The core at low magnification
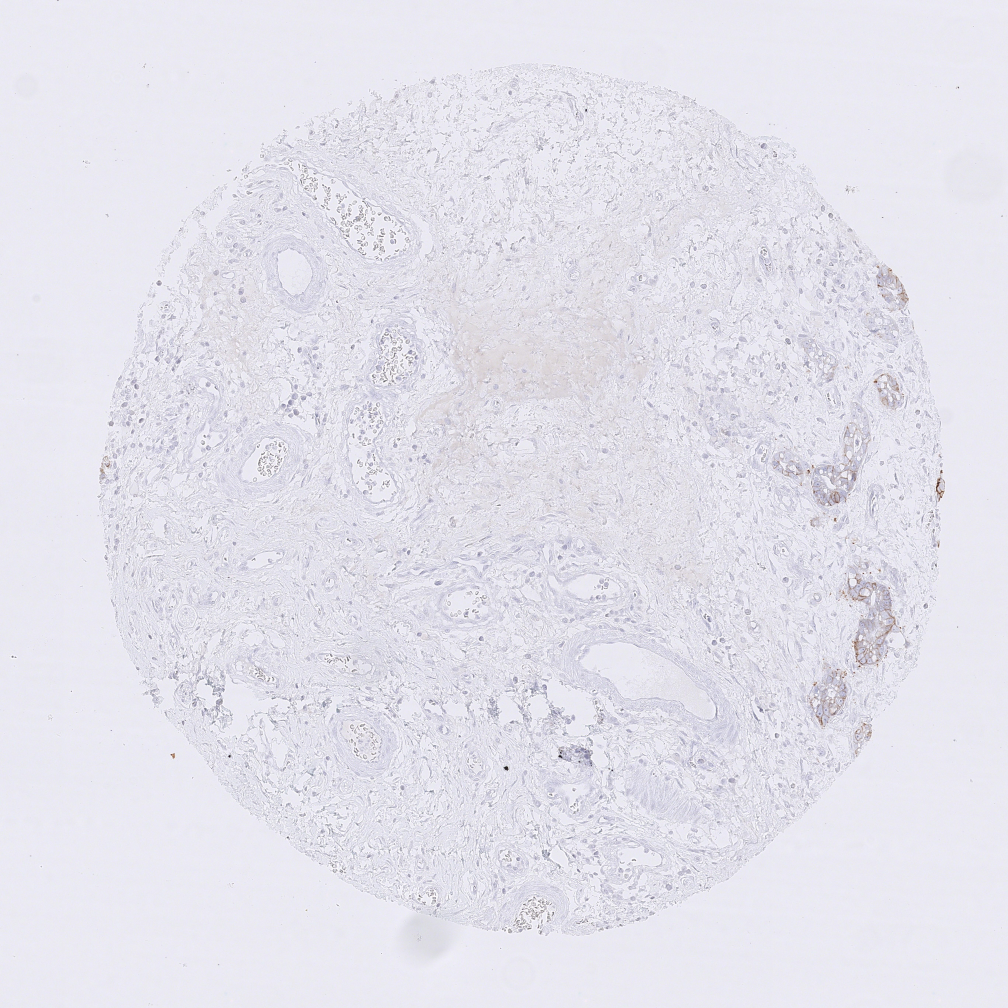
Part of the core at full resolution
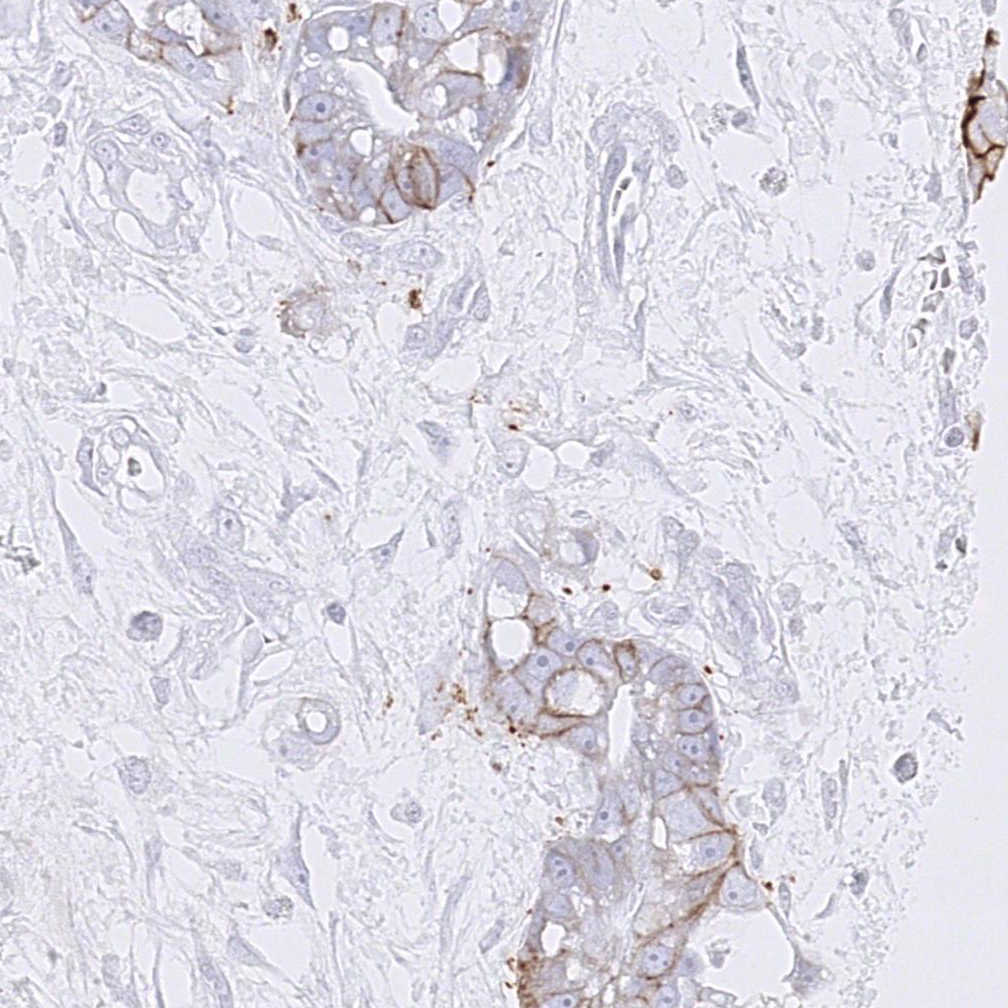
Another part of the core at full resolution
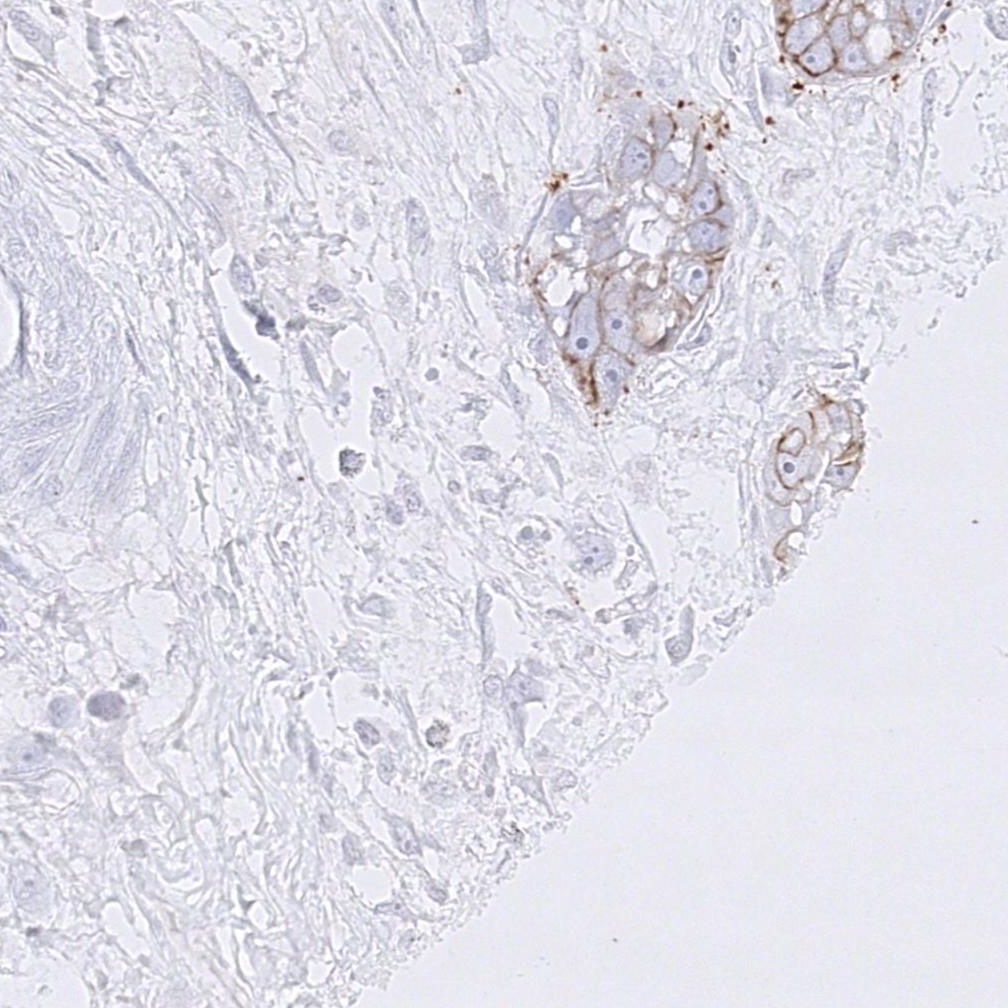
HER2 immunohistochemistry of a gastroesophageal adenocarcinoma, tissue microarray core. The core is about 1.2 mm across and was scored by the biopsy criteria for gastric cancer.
HER2 score: 1+
Interpretation: negative